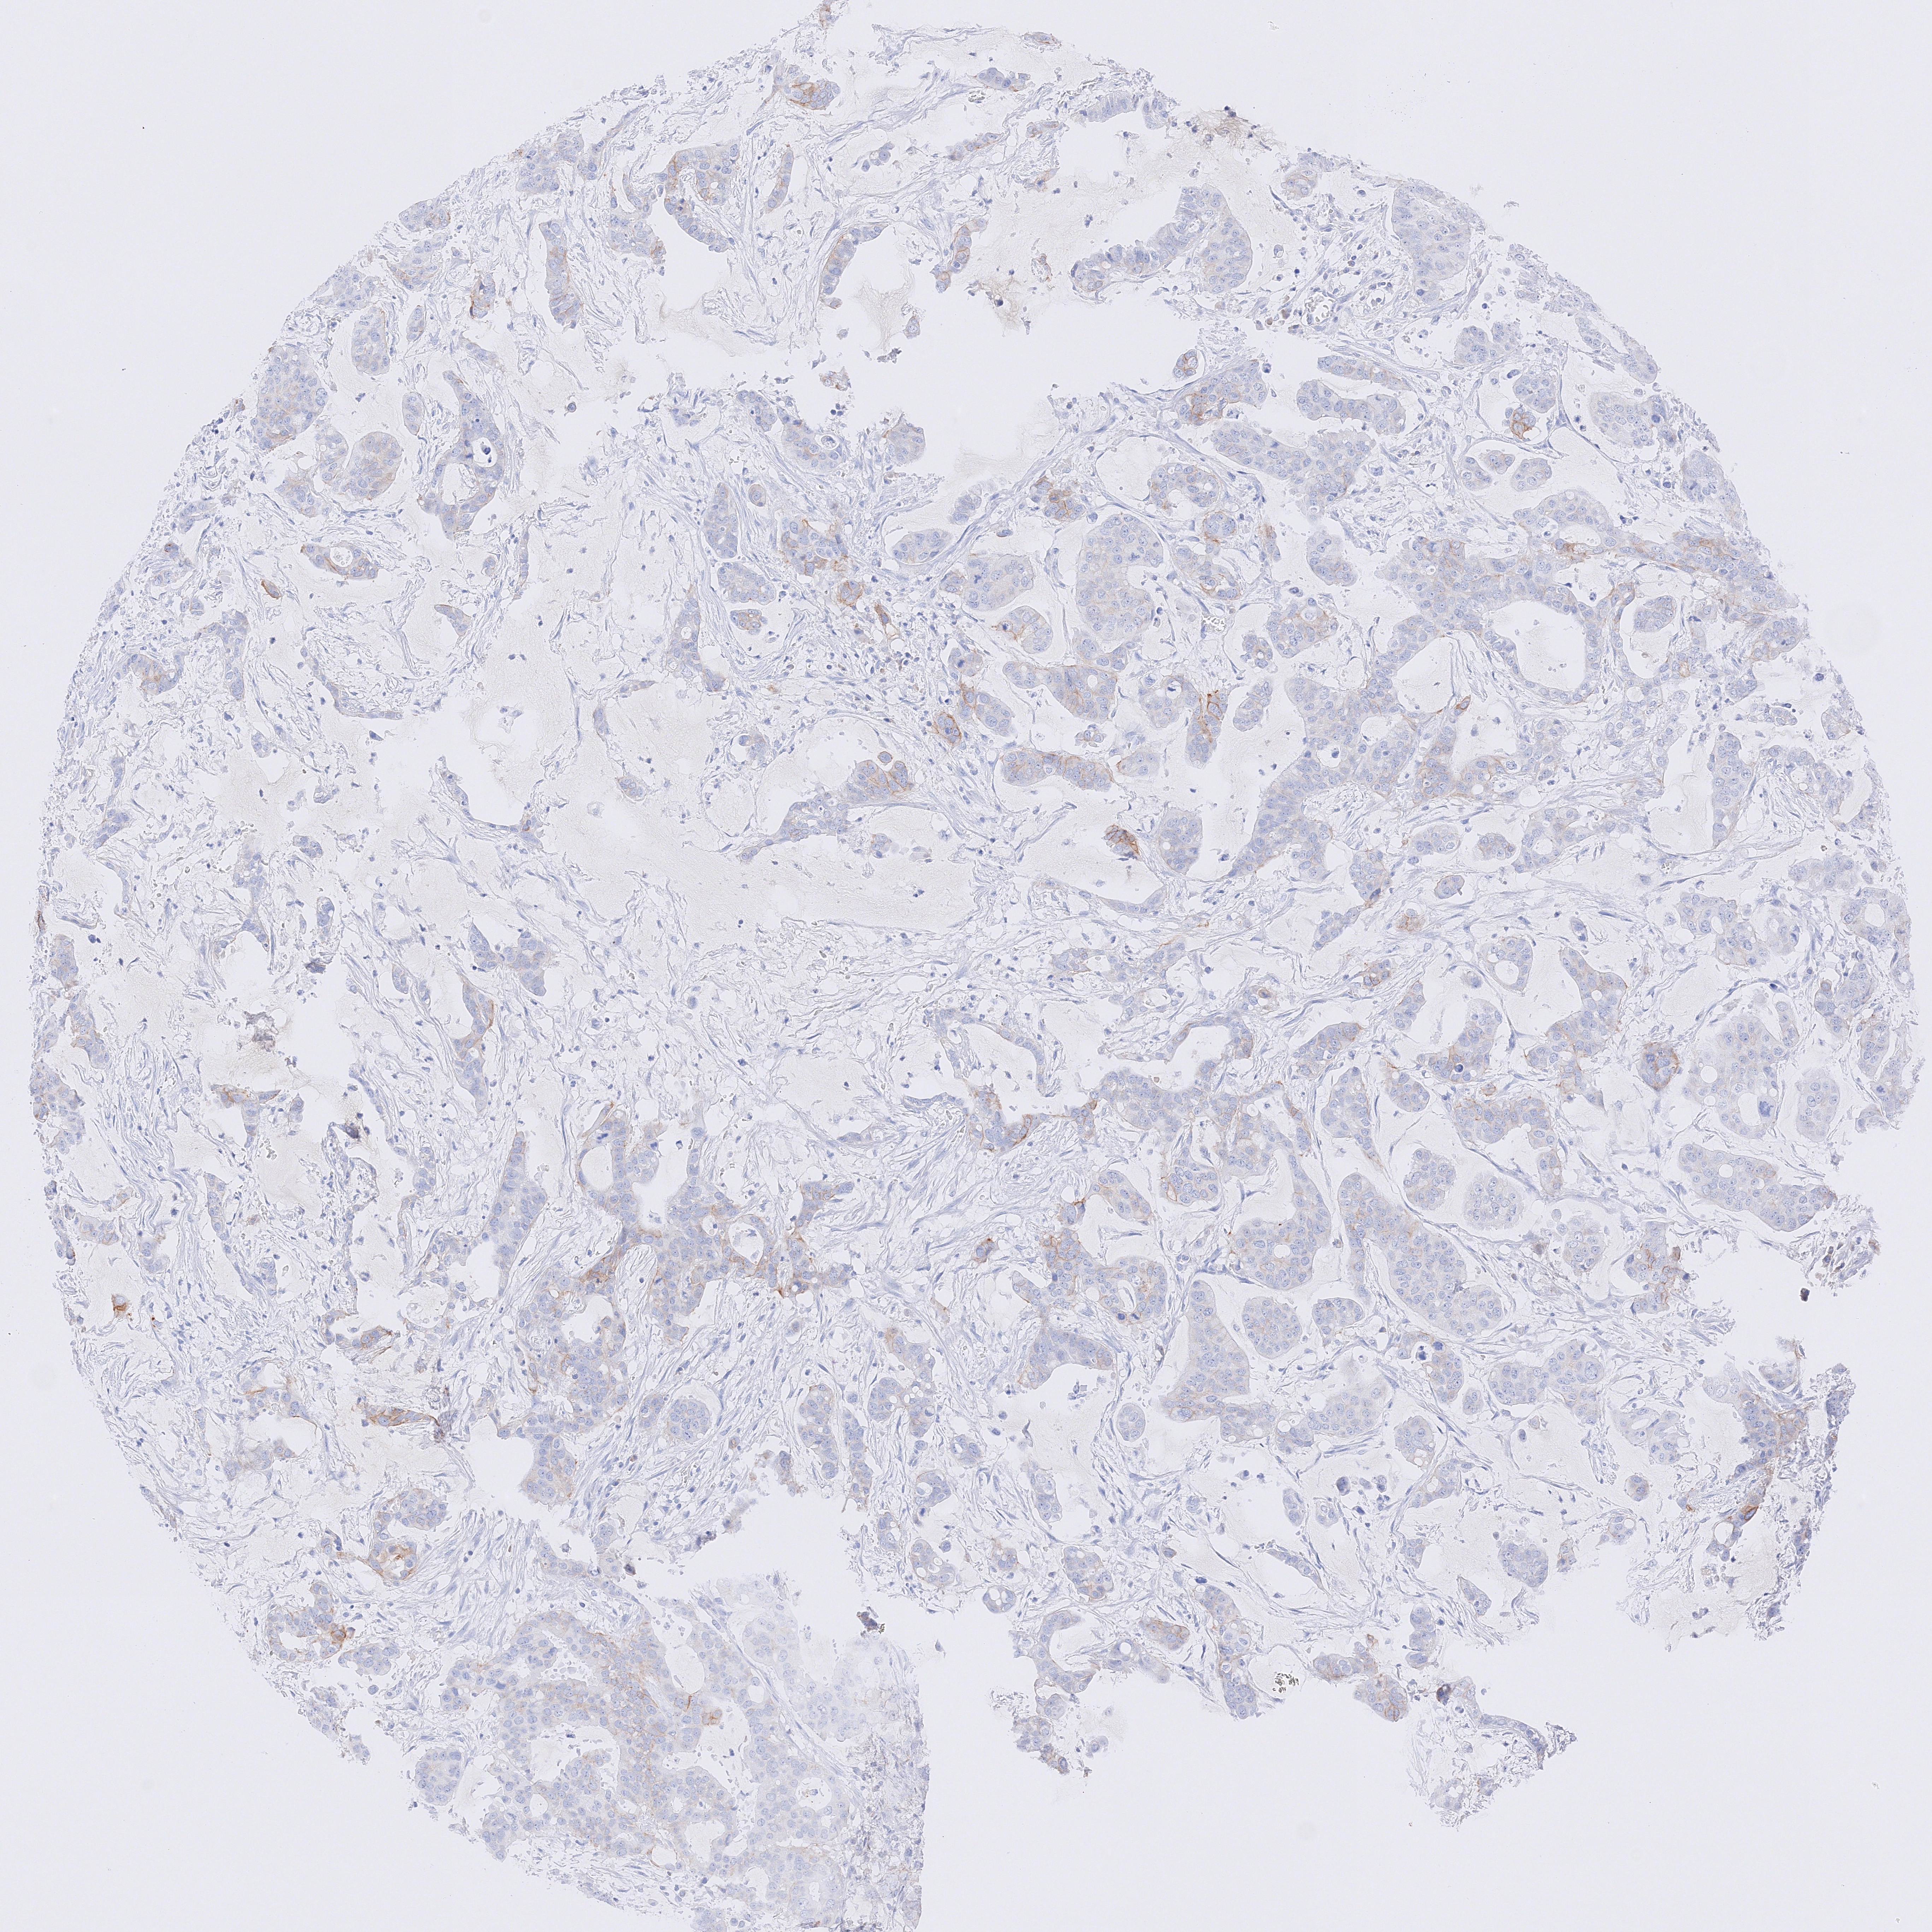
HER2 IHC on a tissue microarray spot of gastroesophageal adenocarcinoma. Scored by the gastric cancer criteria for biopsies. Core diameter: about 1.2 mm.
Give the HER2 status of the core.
This core's HER2 status is negative.